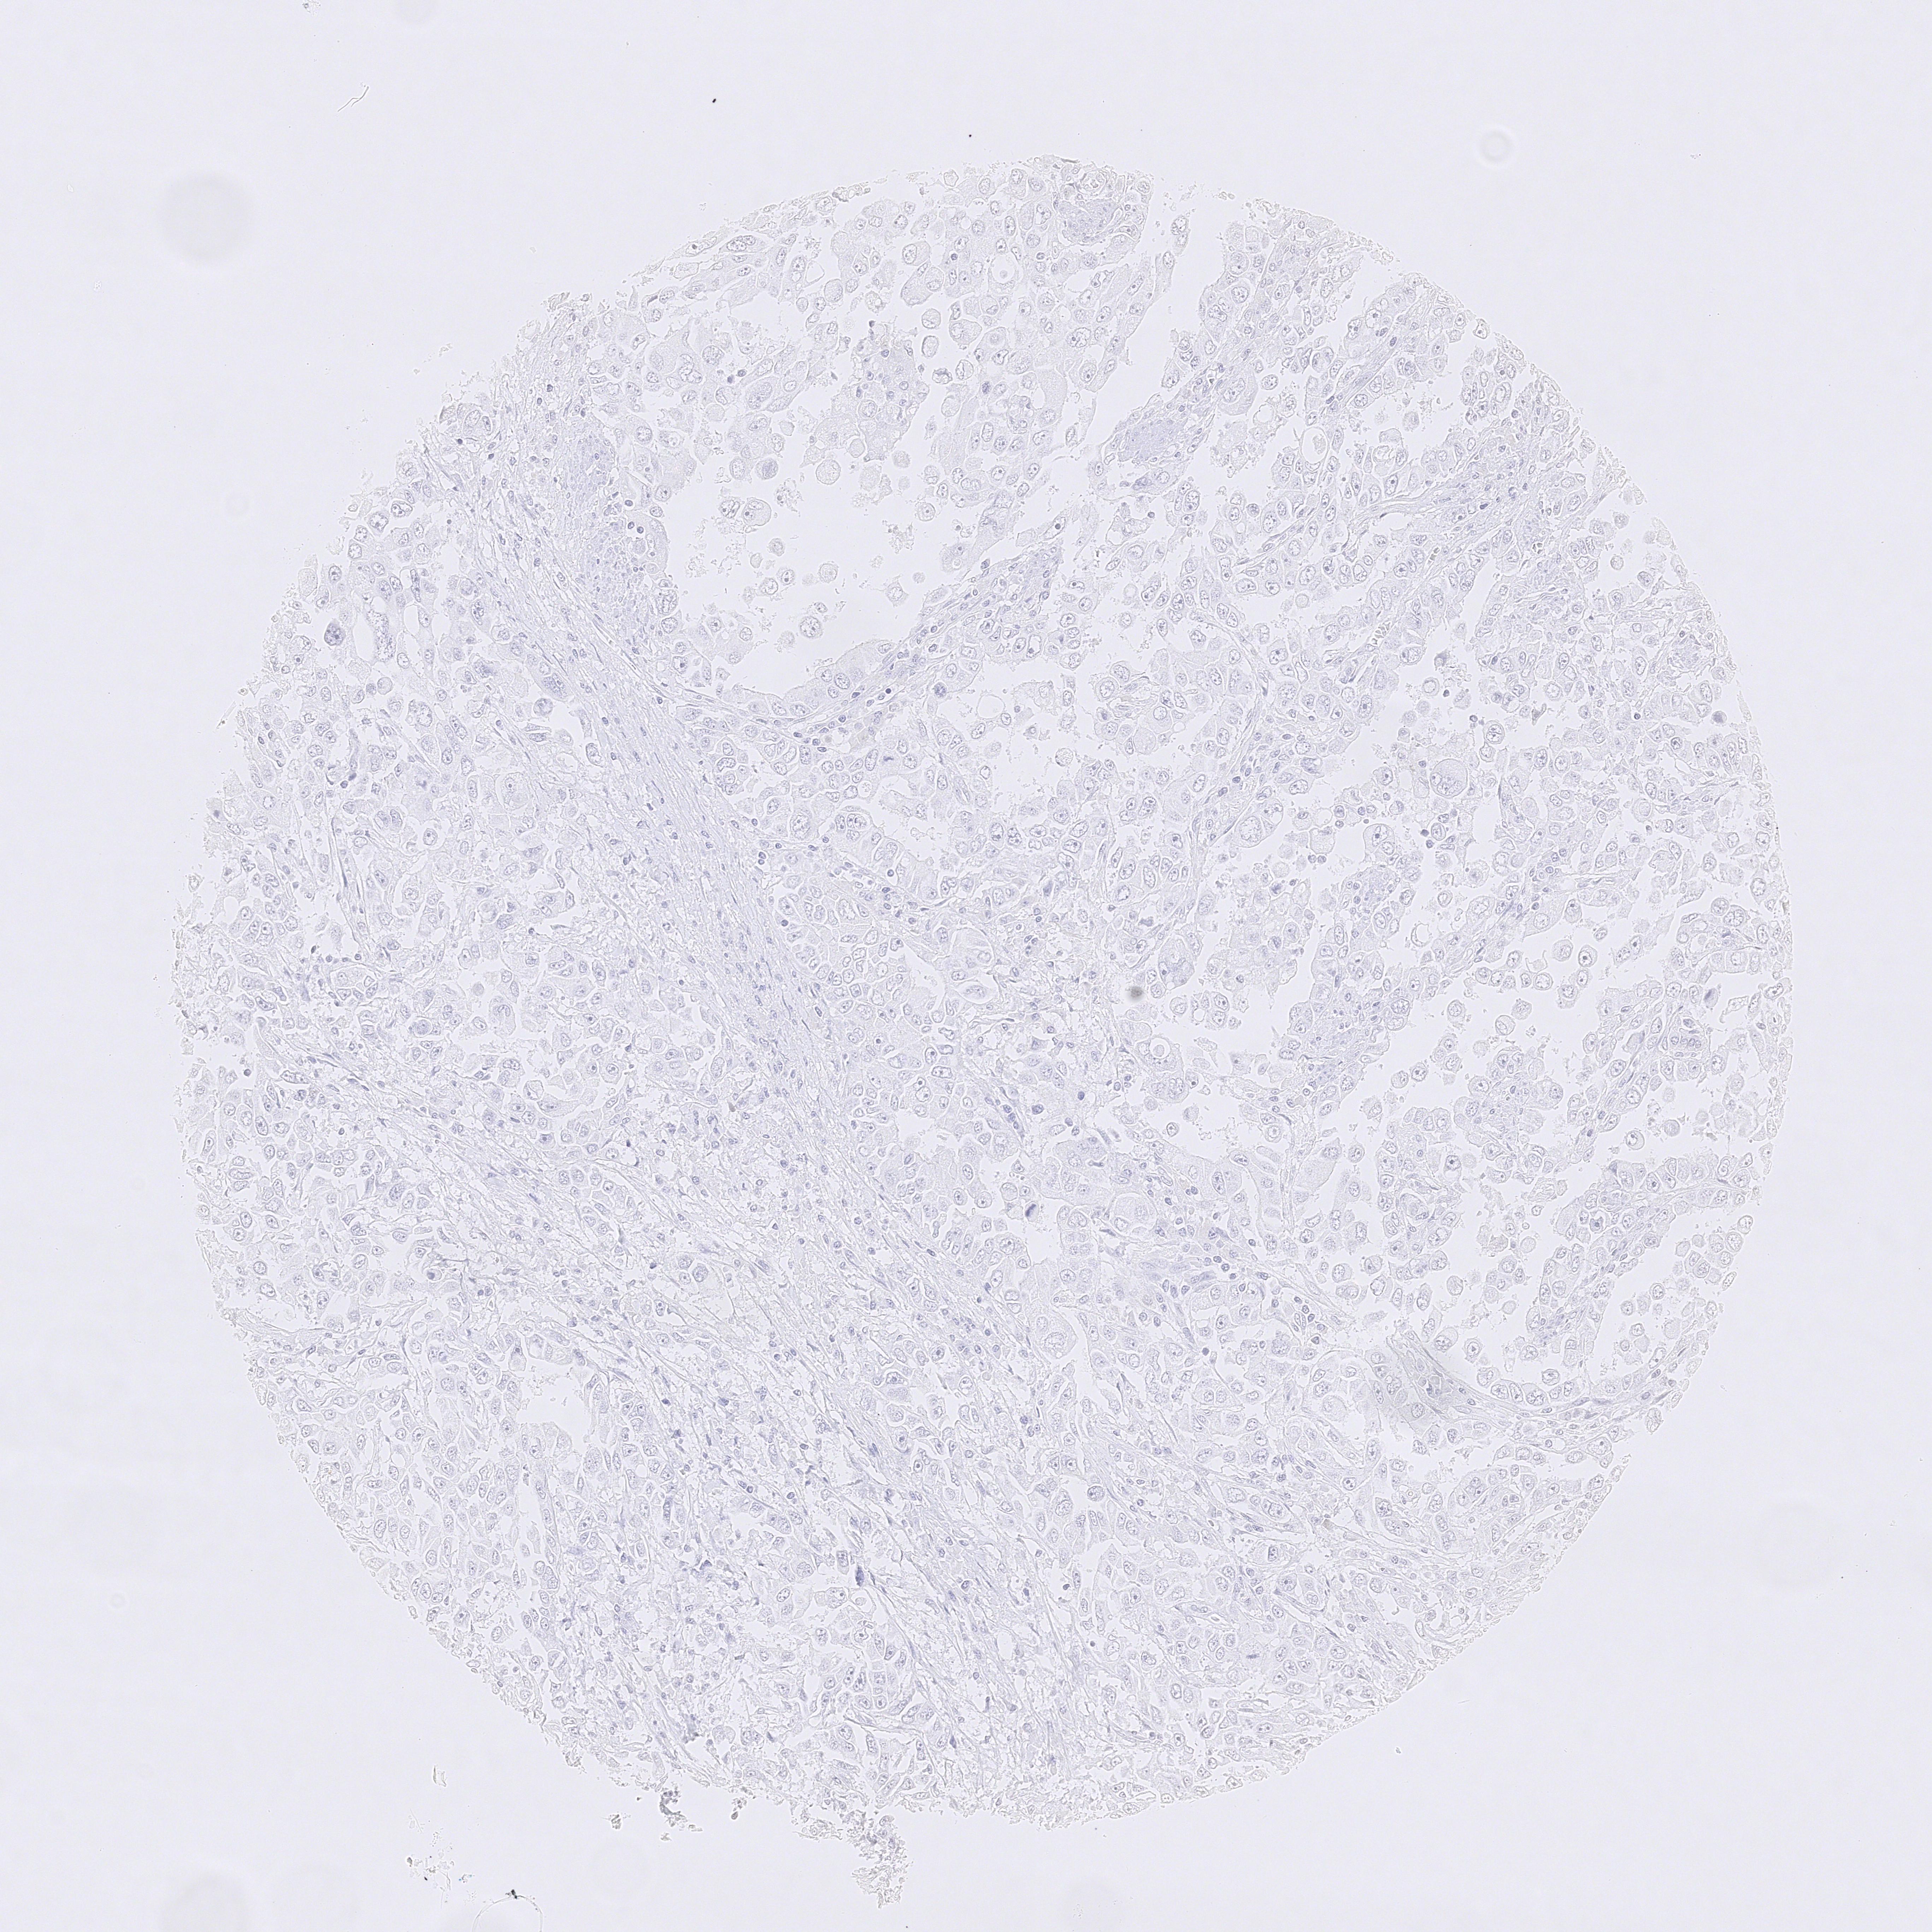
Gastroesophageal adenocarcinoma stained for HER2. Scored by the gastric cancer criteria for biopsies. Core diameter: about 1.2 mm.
HER2 score: 0, negative. This score means no group of 5 or more tumor cells with membrane staining.